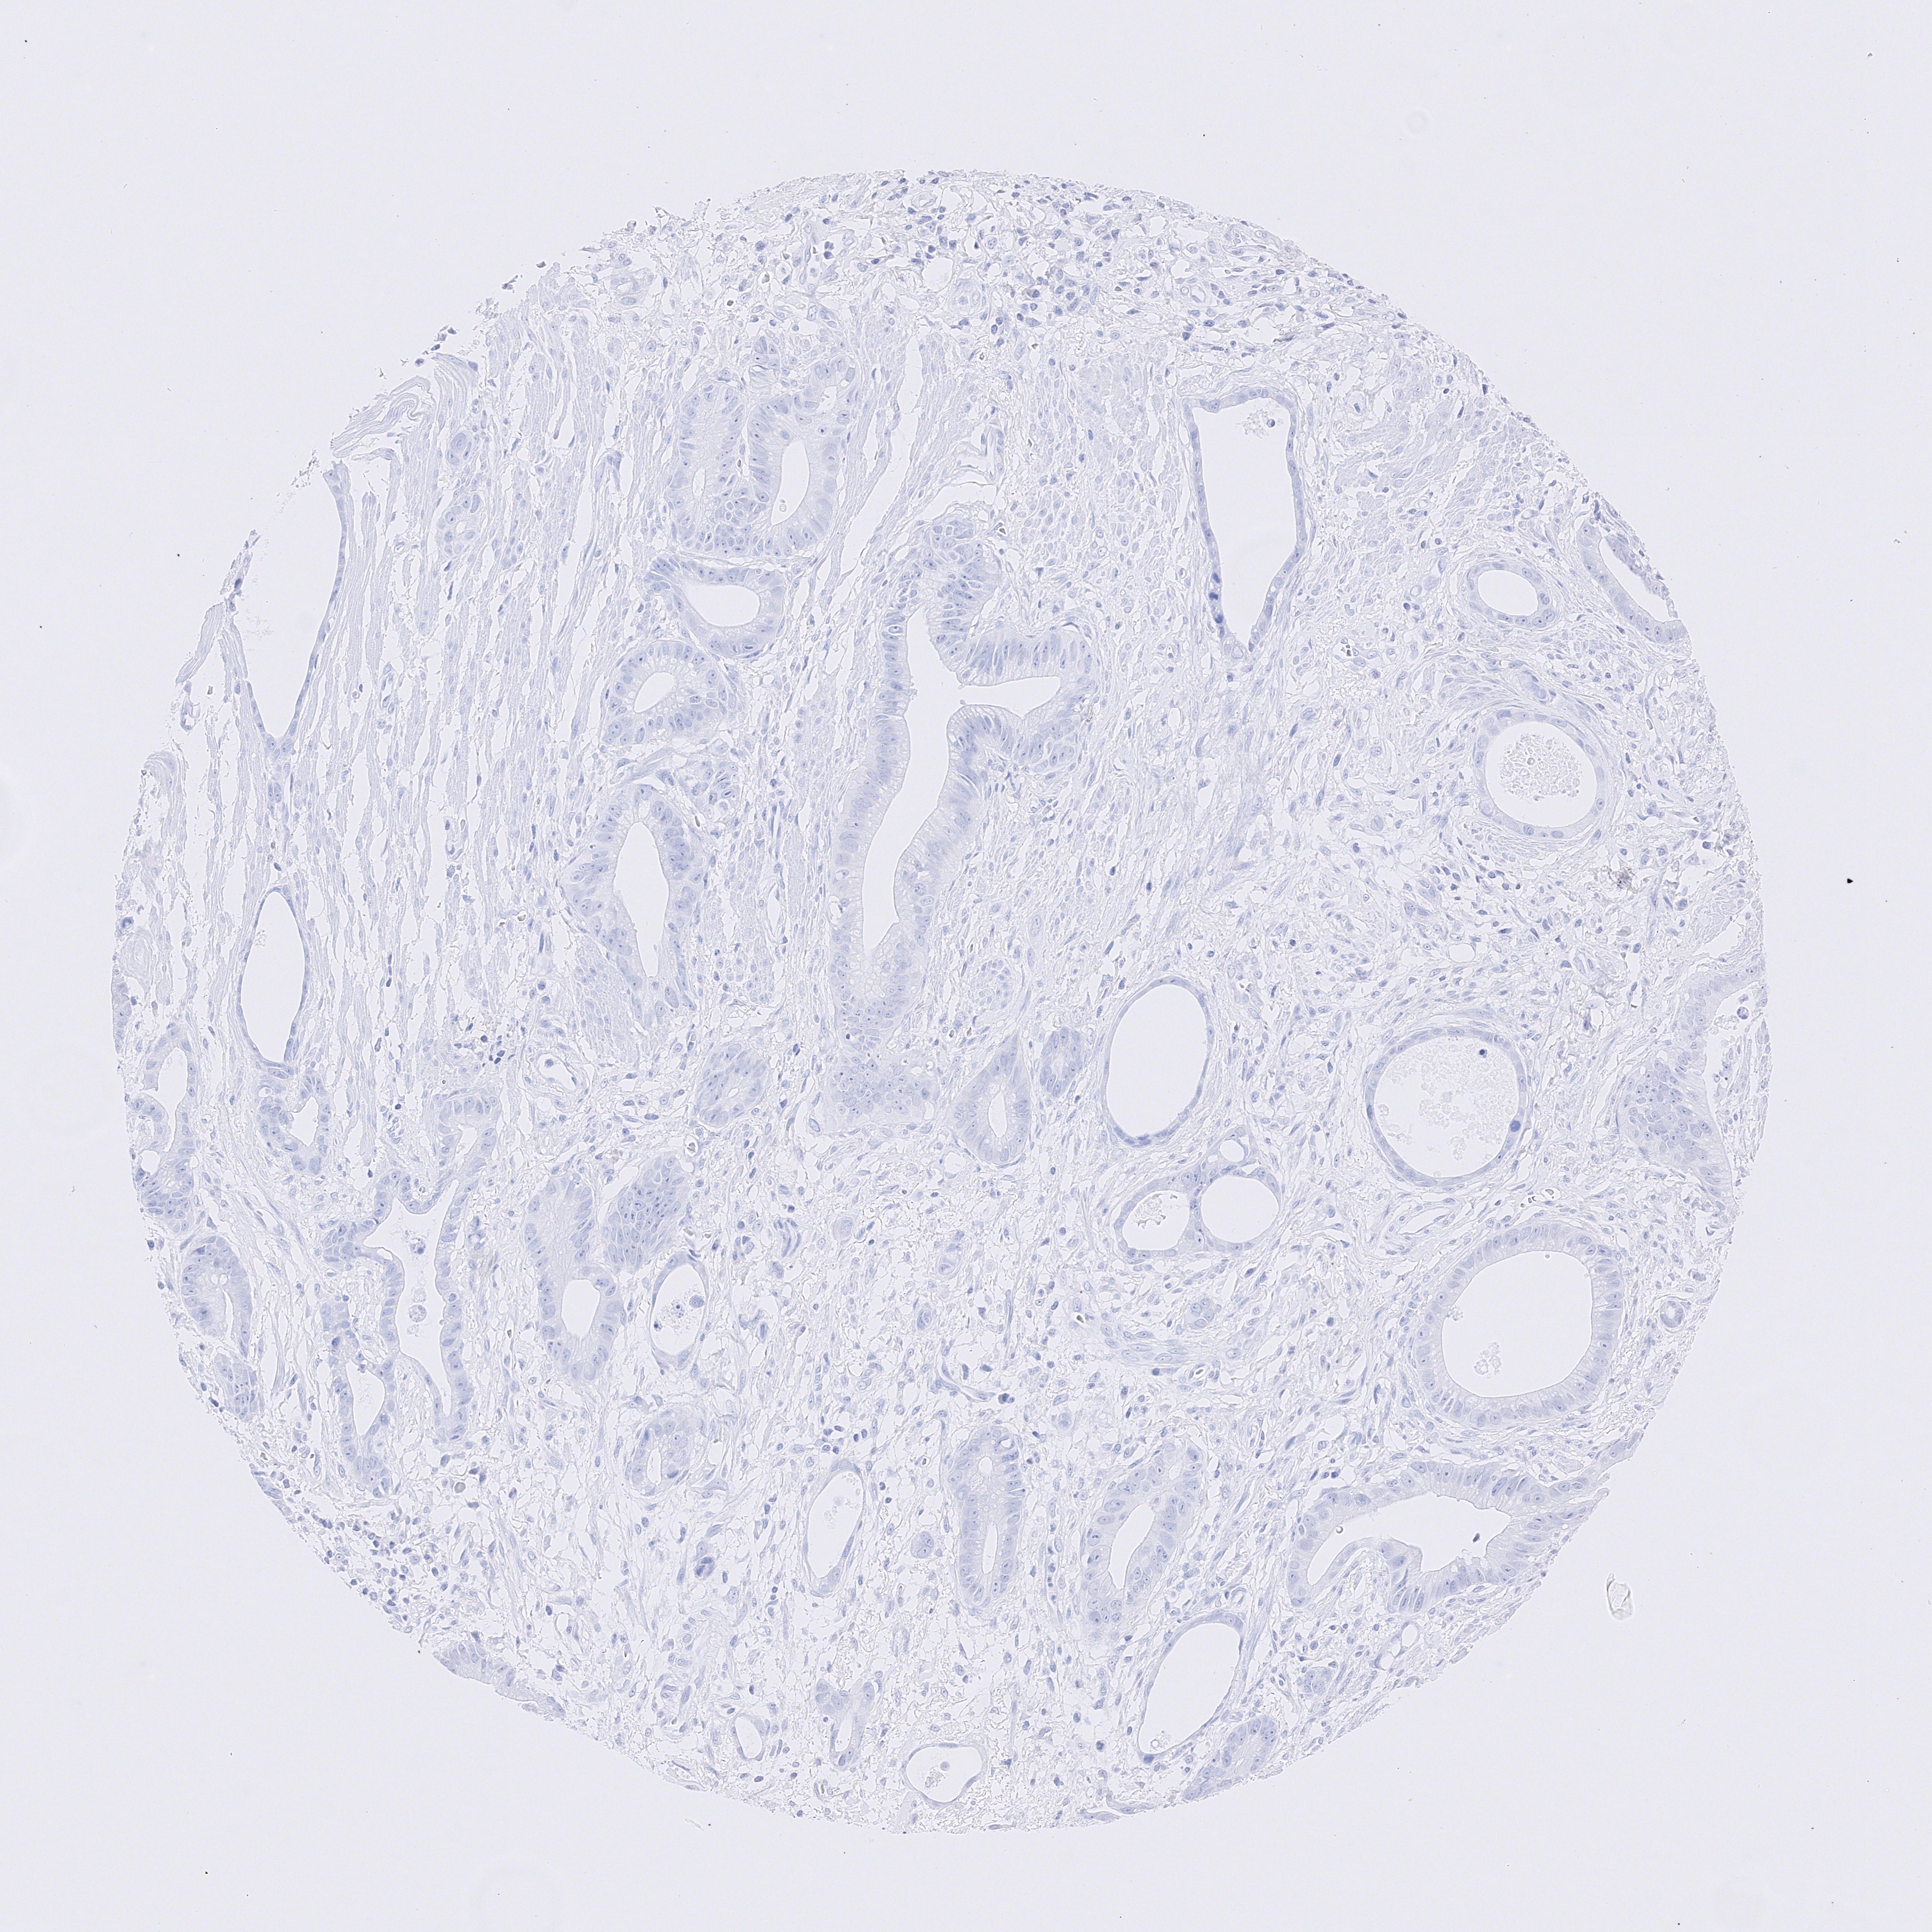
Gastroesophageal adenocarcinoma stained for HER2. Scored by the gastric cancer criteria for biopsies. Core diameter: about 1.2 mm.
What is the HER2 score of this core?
HER2 score 0, negative.